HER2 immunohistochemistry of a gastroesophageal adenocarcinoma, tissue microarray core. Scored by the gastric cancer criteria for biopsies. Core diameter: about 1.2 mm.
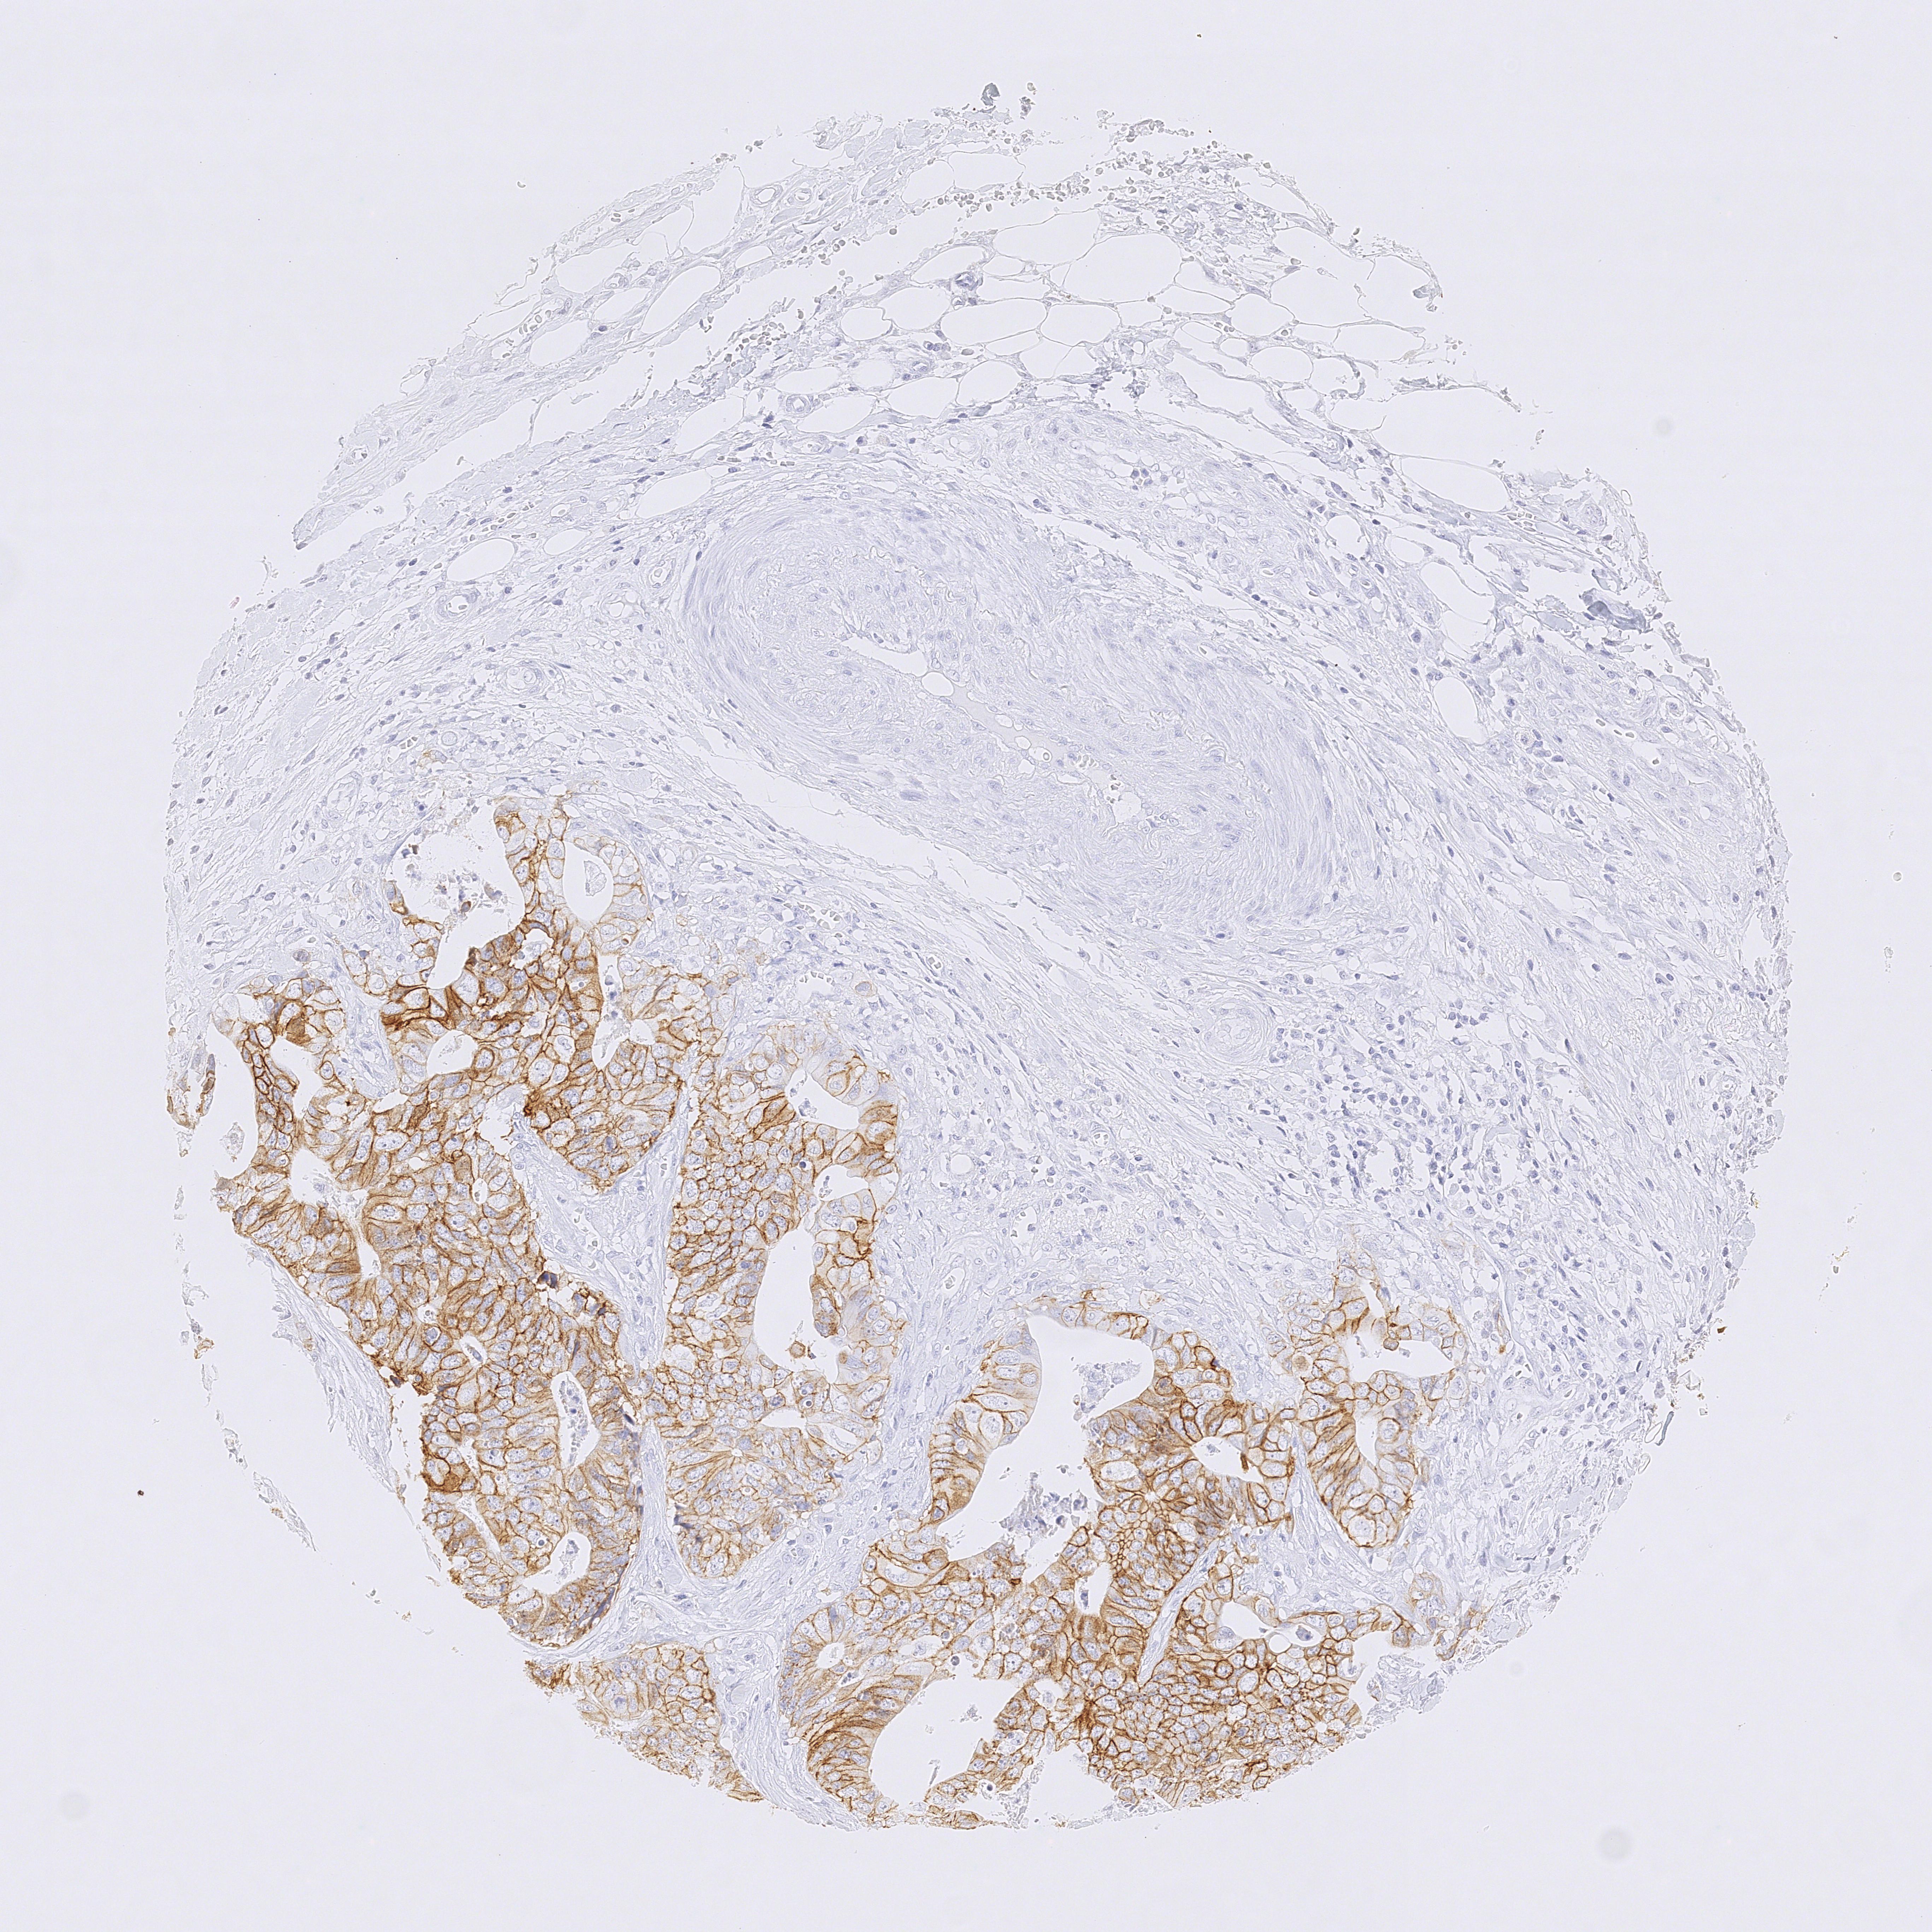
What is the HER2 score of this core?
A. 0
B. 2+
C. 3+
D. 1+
C. 3+